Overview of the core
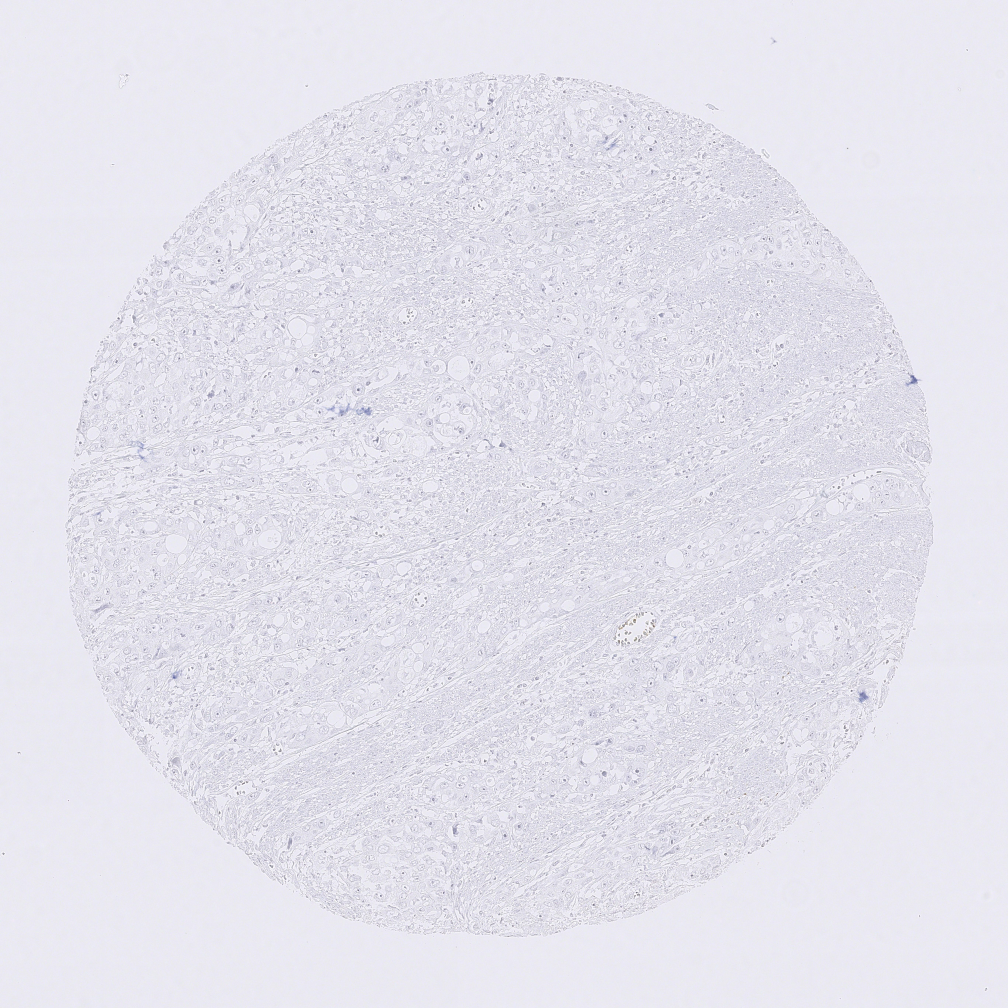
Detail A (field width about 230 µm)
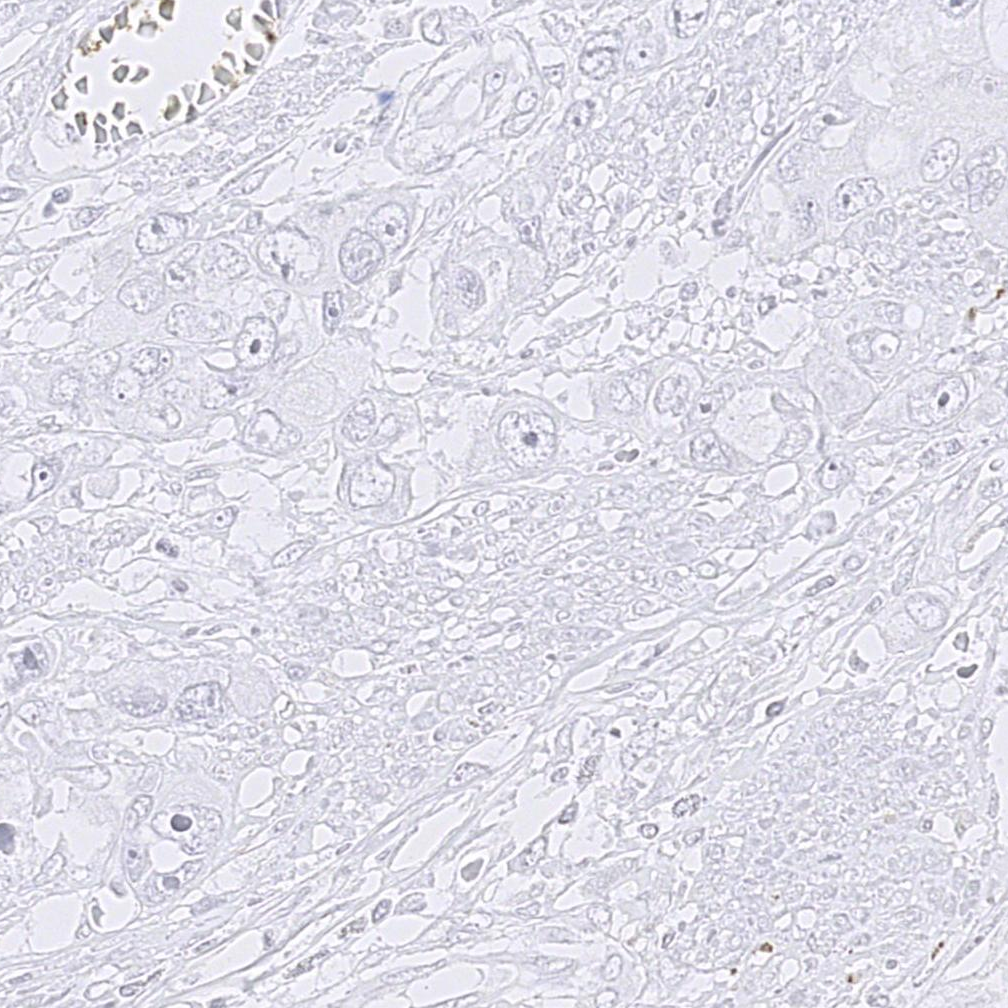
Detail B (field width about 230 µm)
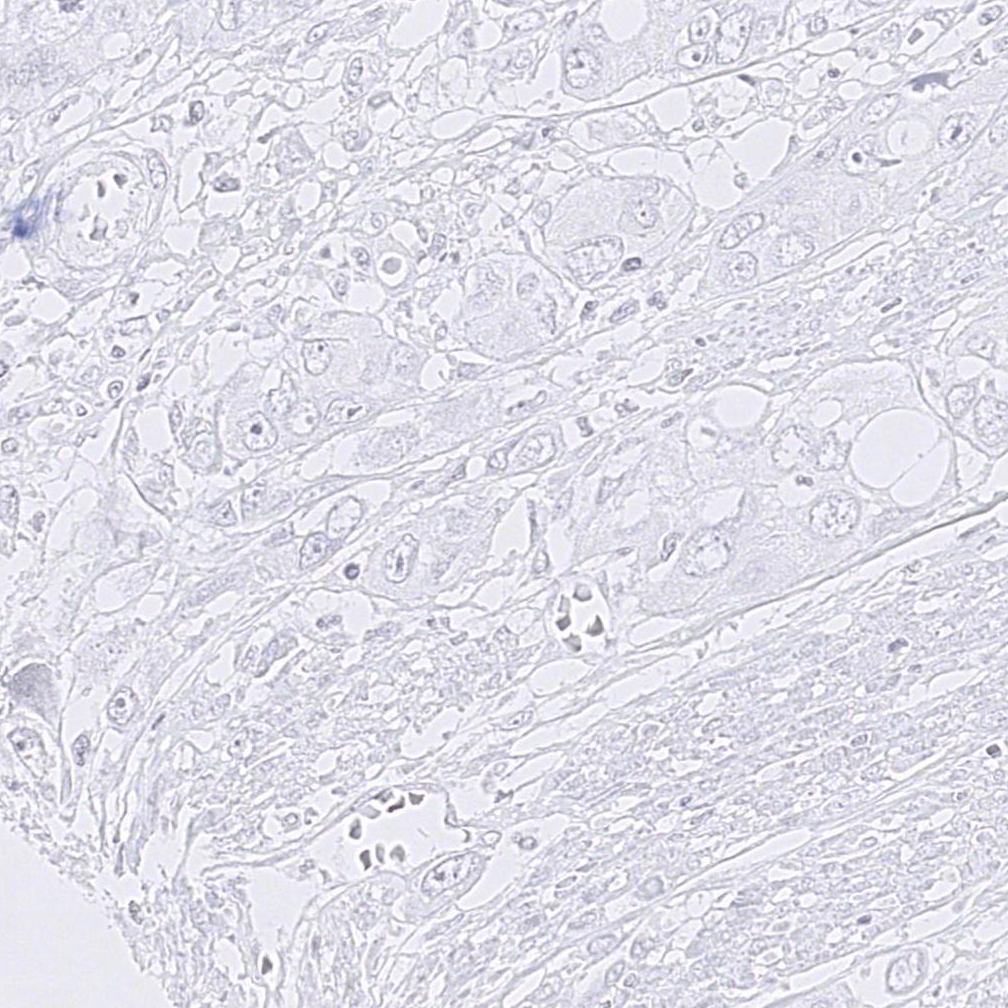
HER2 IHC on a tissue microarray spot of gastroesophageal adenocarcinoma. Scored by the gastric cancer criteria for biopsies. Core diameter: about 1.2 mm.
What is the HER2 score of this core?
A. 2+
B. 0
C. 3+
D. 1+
B. 0